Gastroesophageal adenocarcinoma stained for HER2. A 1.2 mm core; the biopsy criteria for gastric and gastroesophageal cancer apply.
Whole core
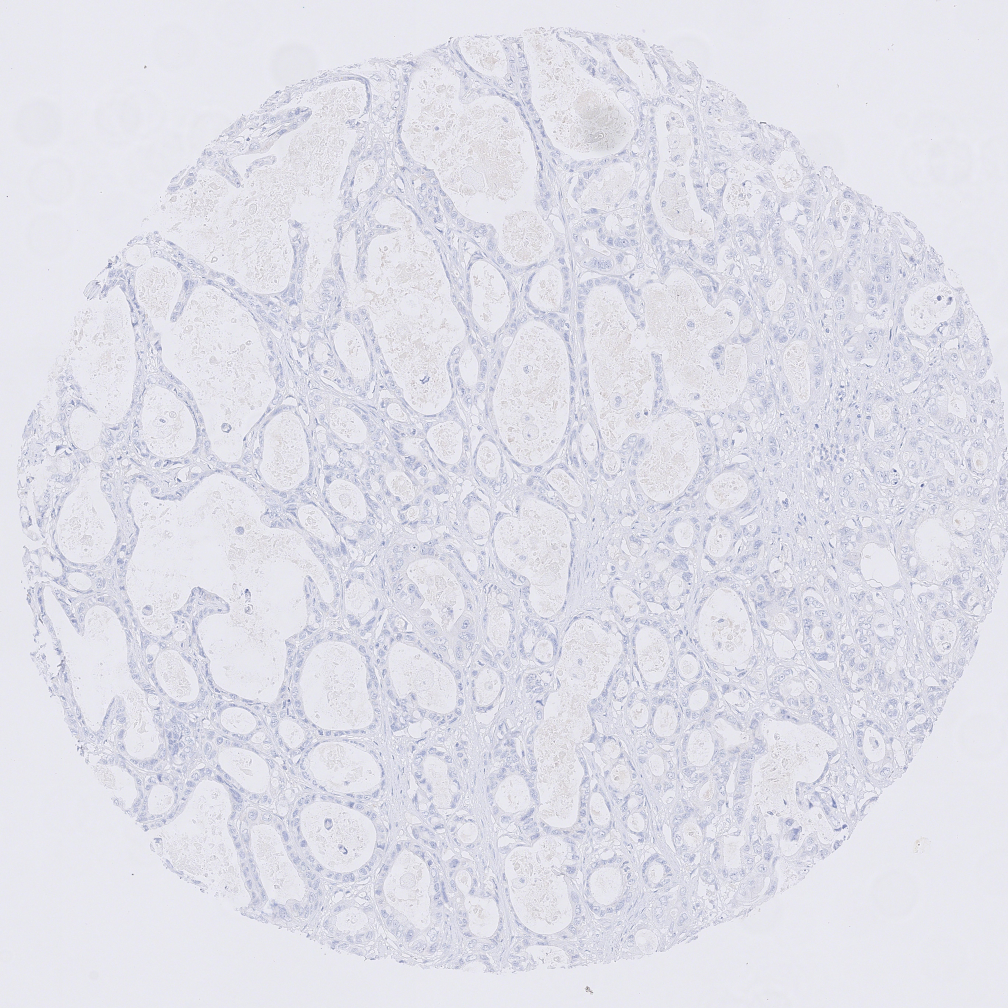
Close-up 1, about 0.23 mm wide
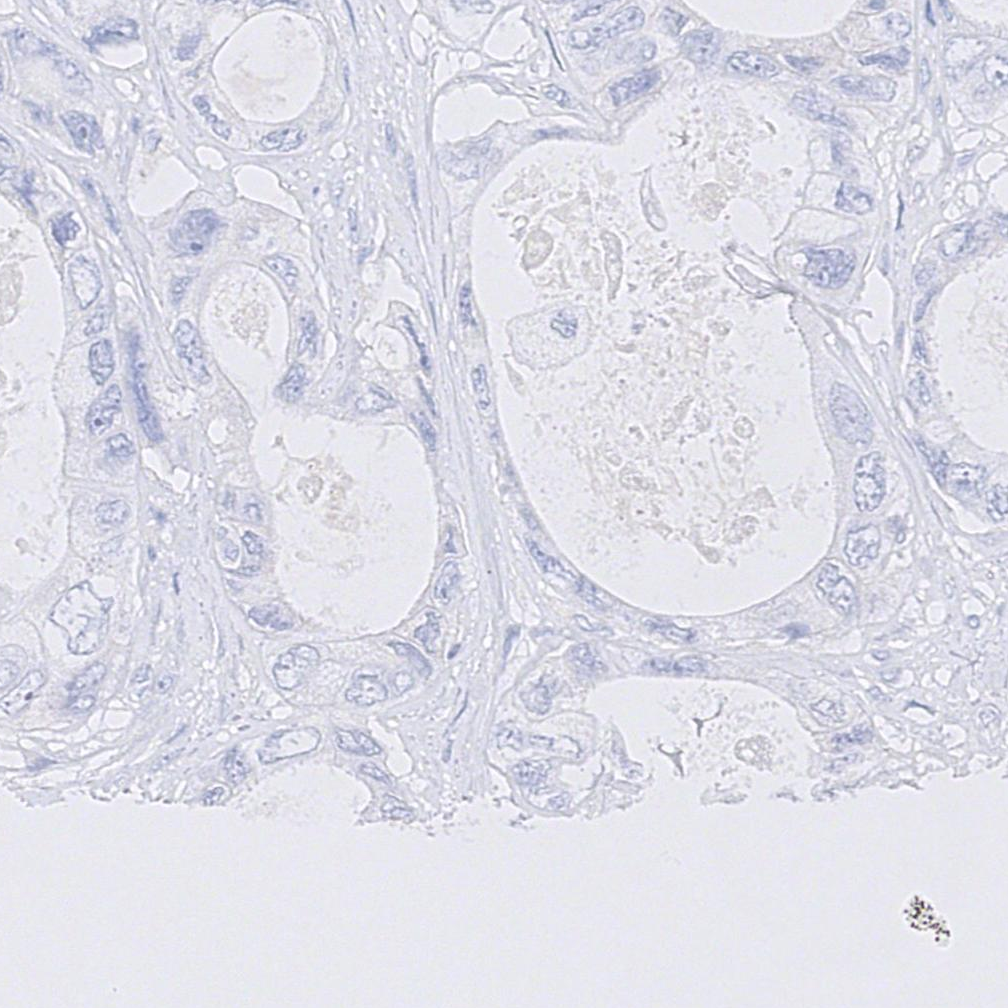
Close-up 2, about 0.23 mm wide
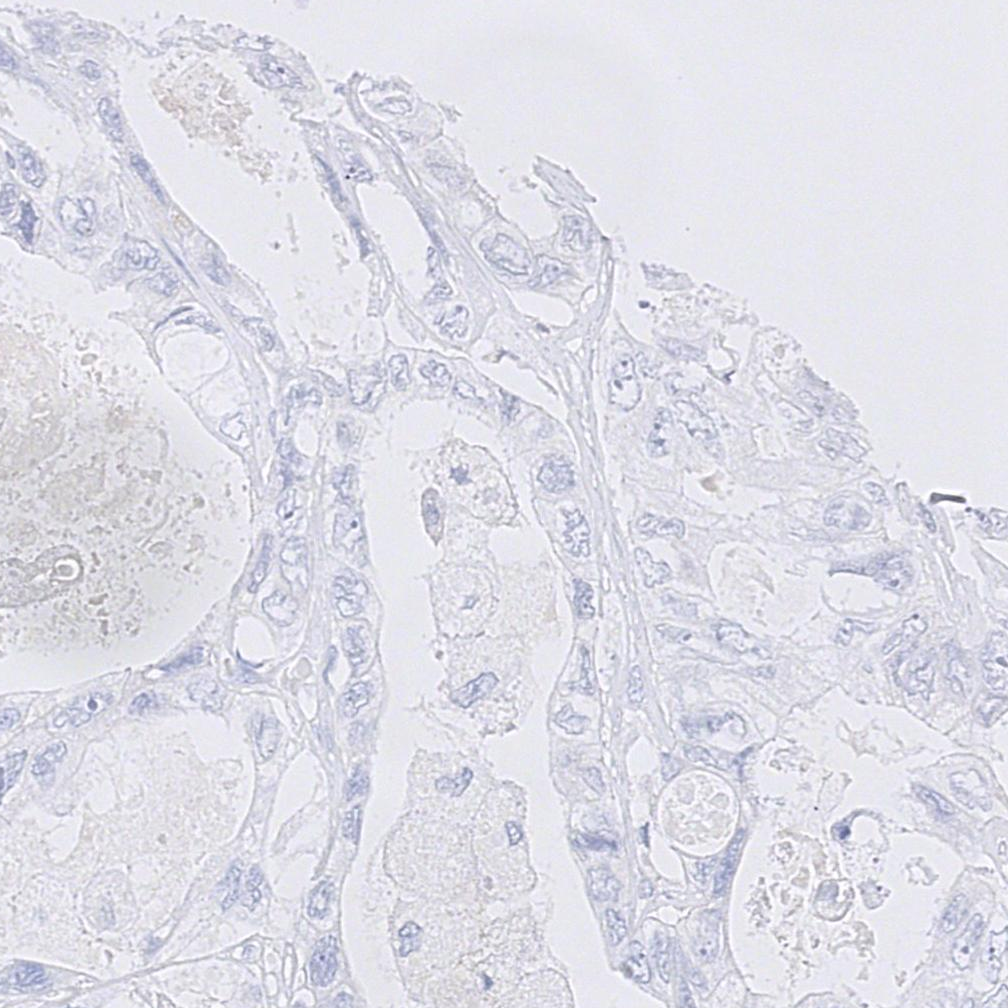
This core's HER2 status is negative.